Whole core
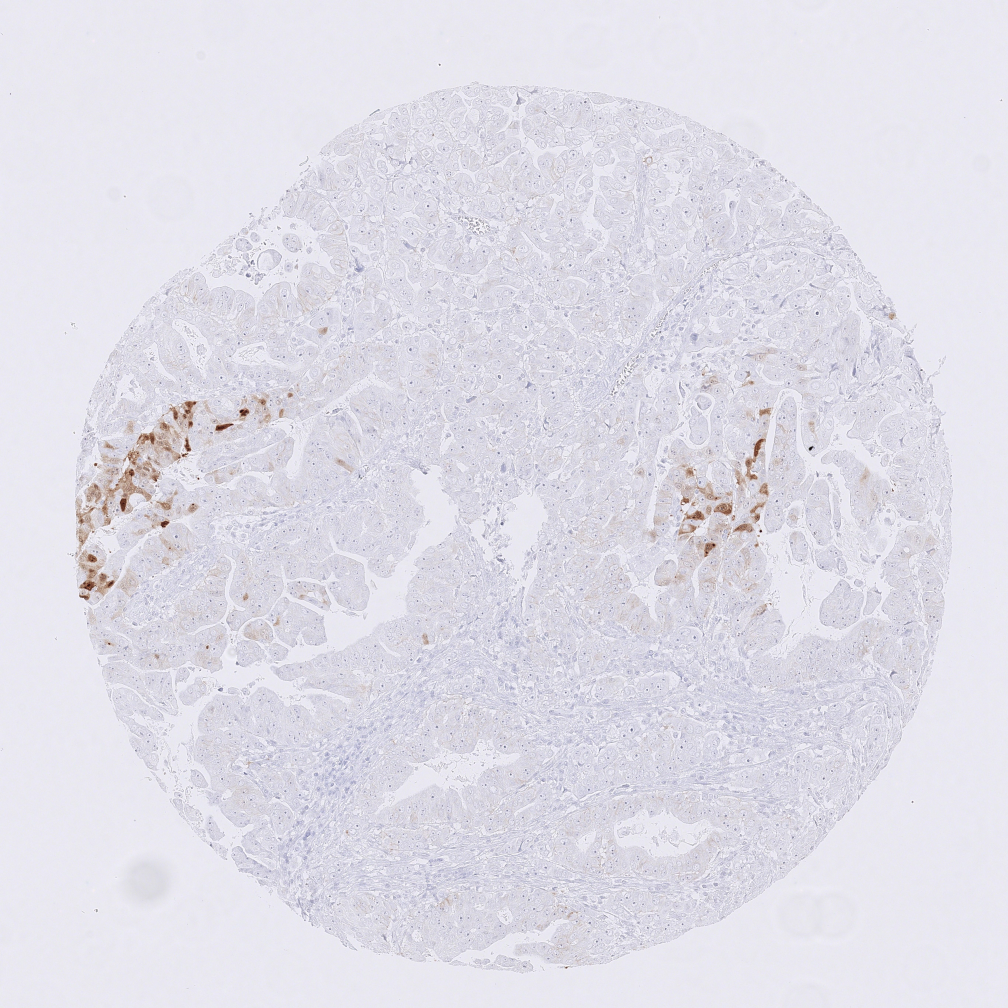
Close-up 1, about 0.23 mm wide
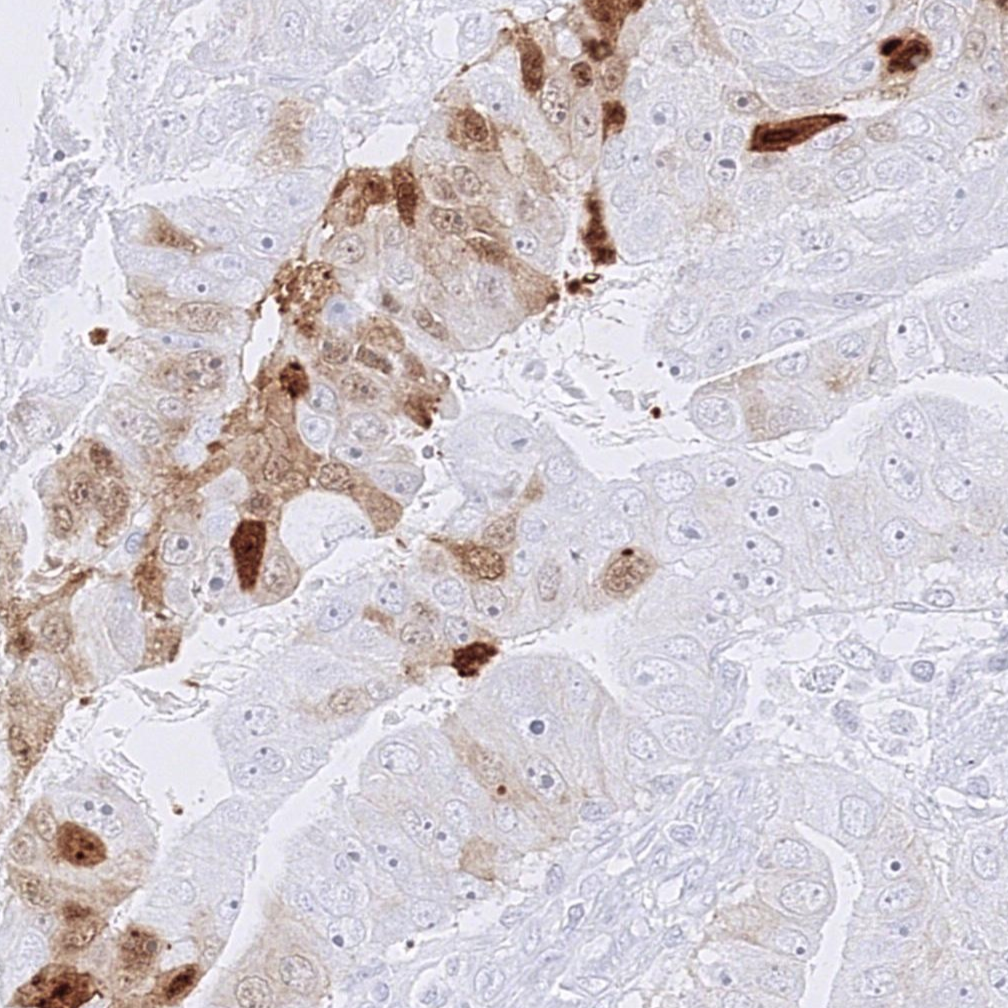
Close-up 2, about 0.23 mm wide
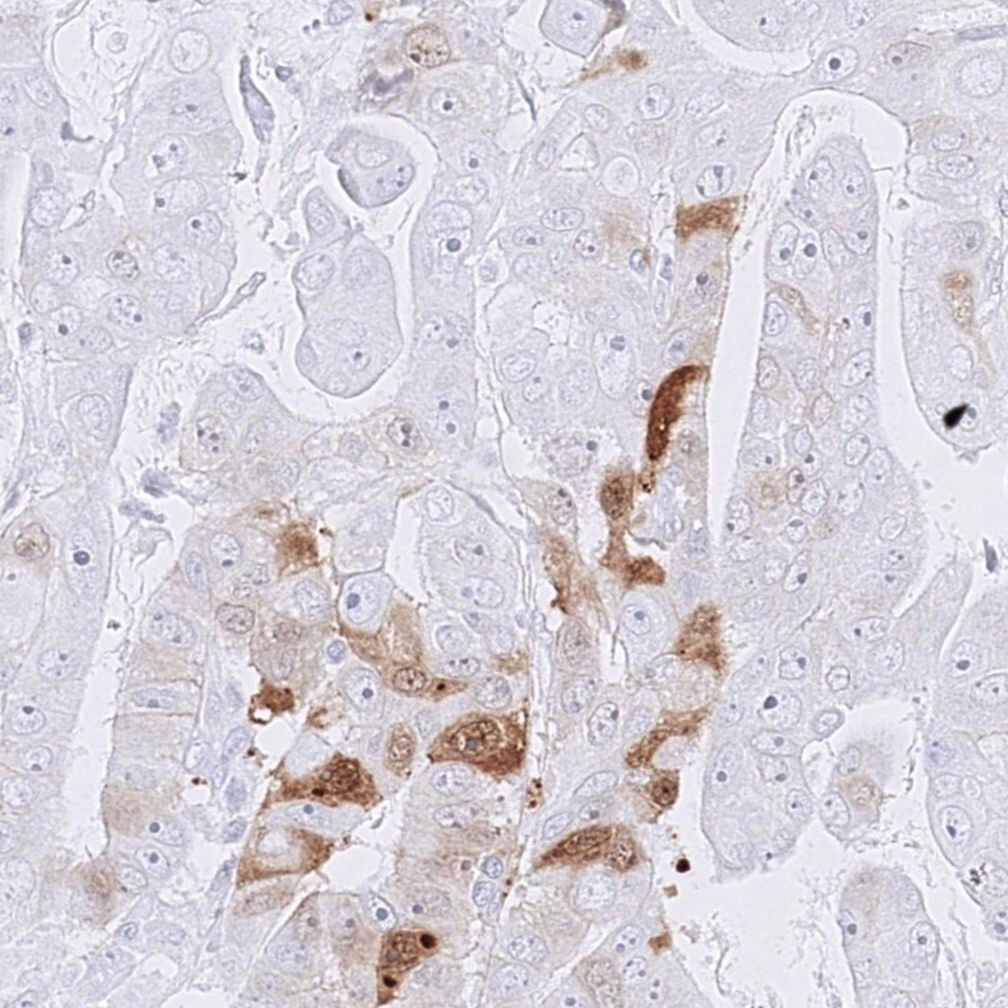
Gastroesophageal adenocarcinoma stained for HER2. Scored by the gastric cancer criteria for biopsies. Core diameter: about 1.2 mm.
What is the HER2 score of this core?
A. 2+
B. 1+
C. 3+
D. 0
B. 1+